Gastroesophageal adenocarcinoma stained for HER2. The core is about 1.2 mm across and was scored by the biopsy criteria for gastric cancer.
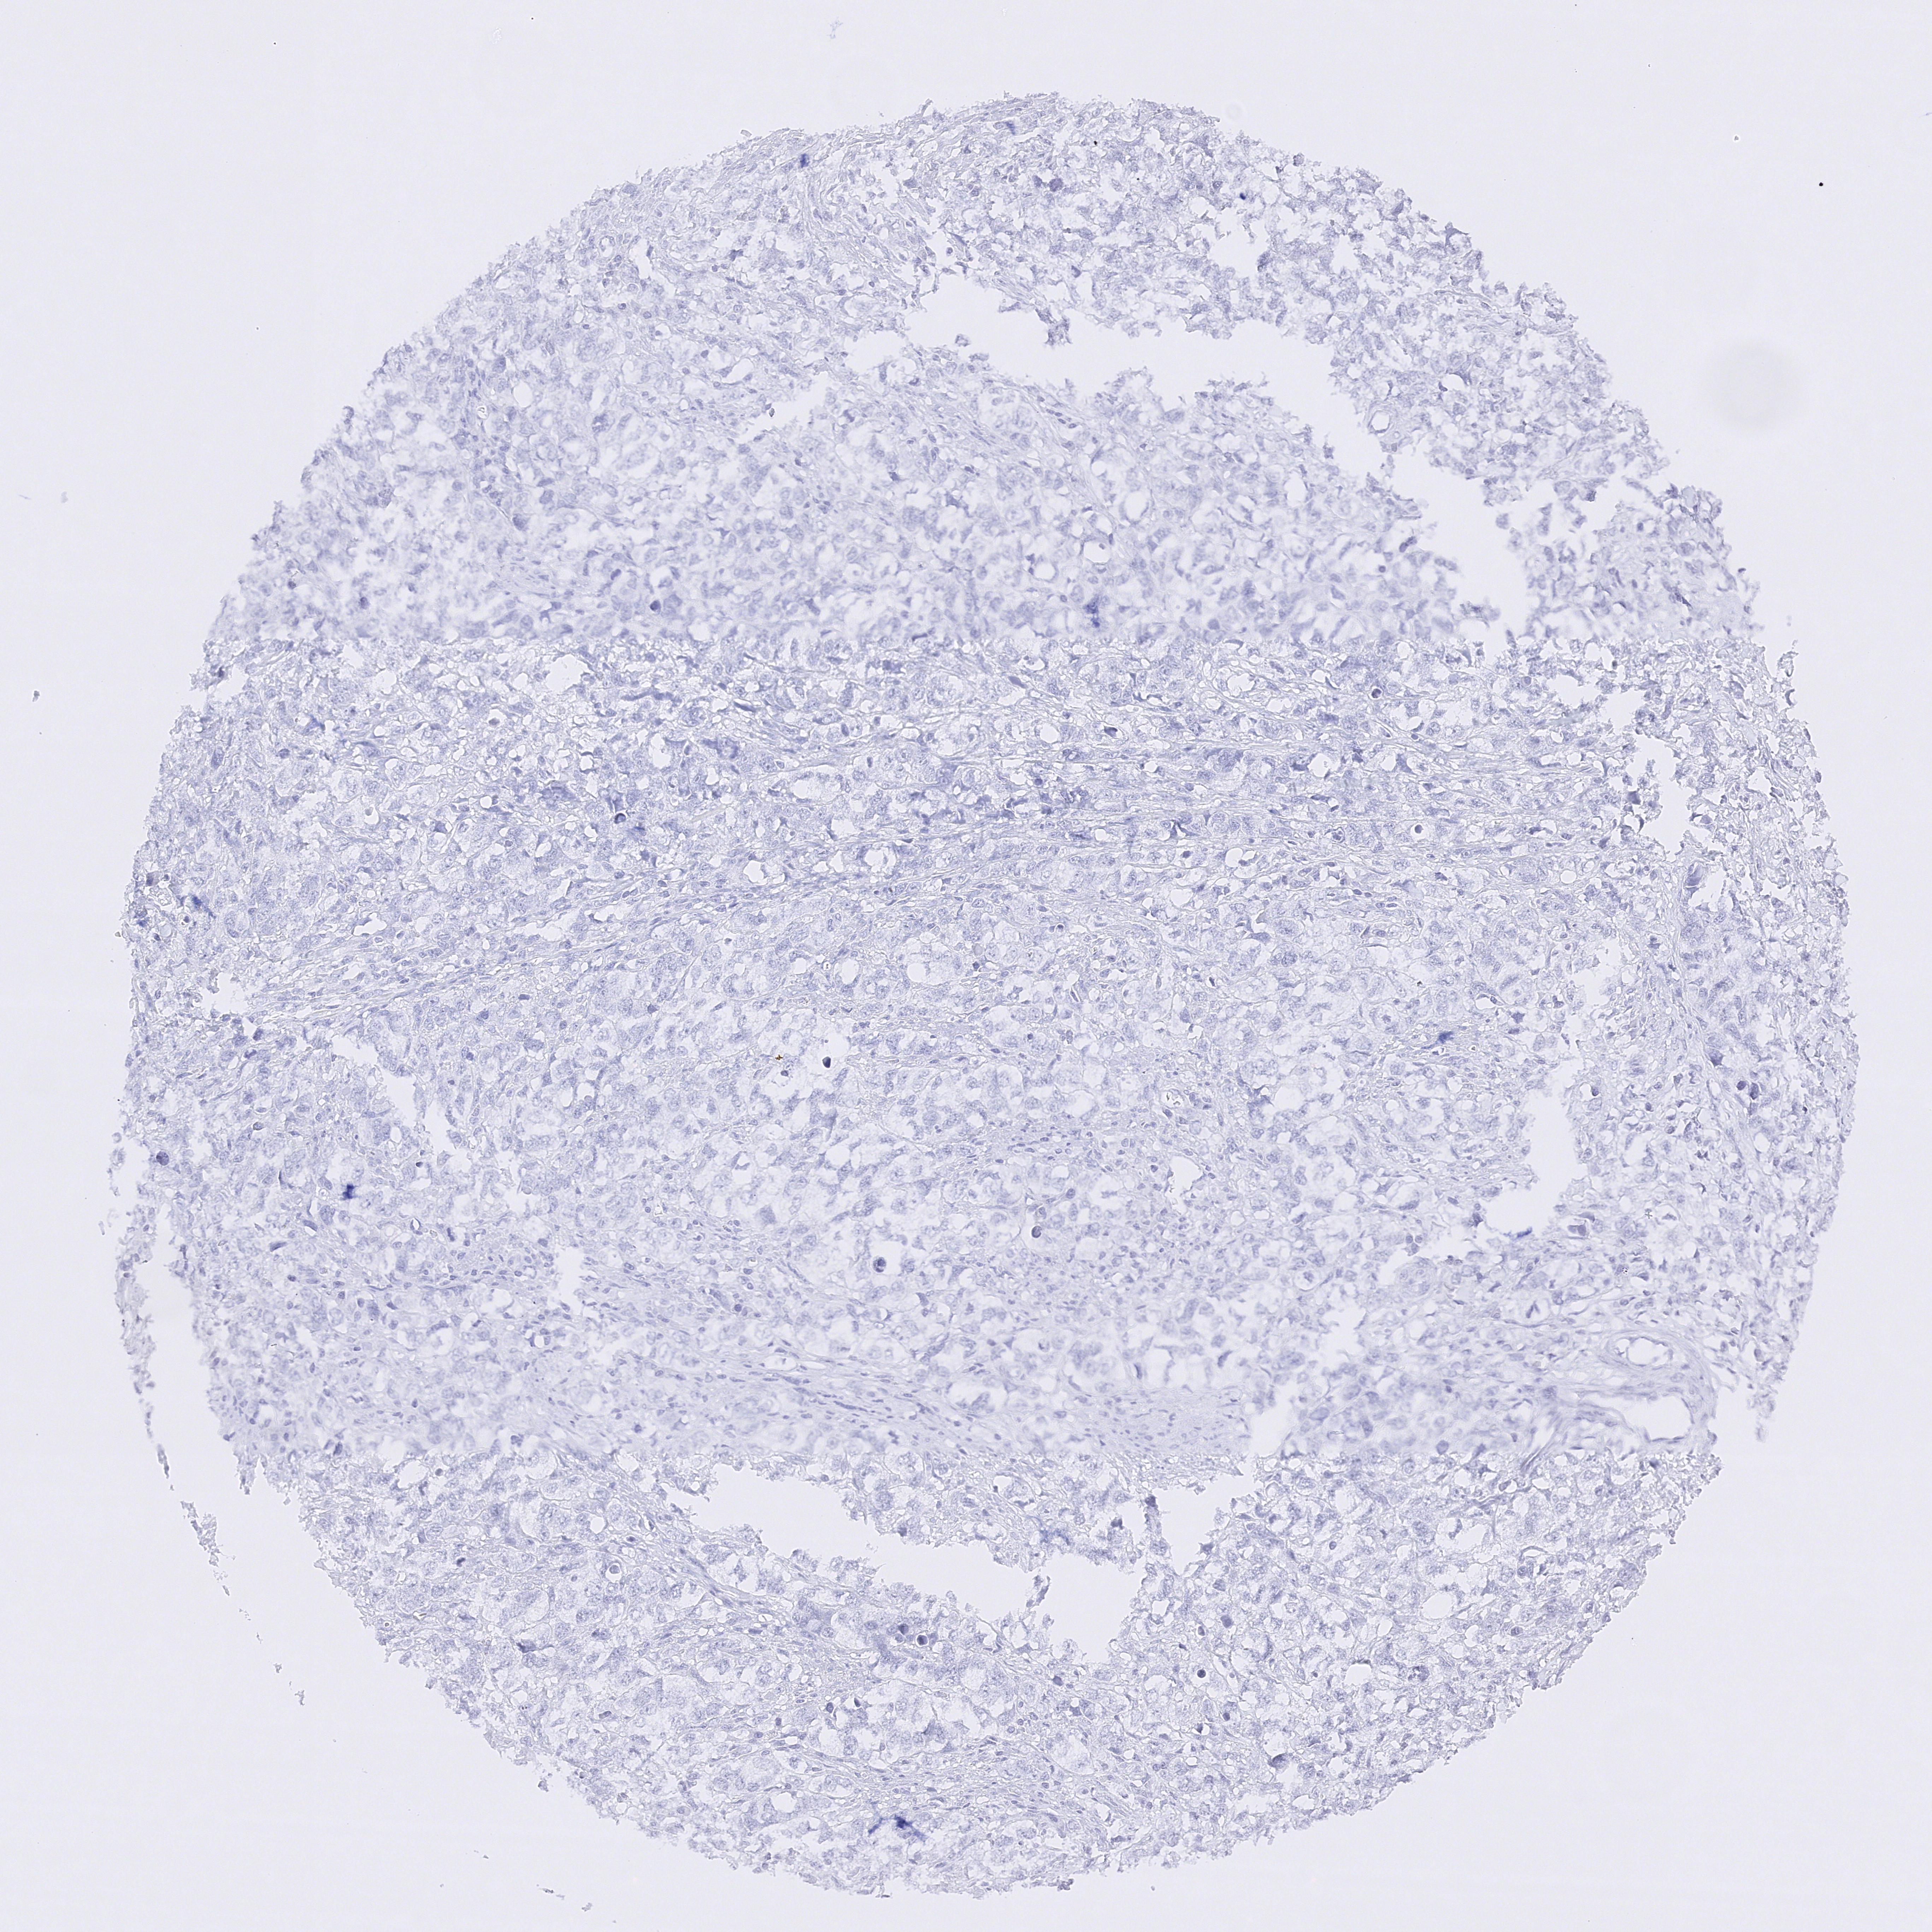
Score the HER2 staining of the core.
IHC score: 0 (negative).